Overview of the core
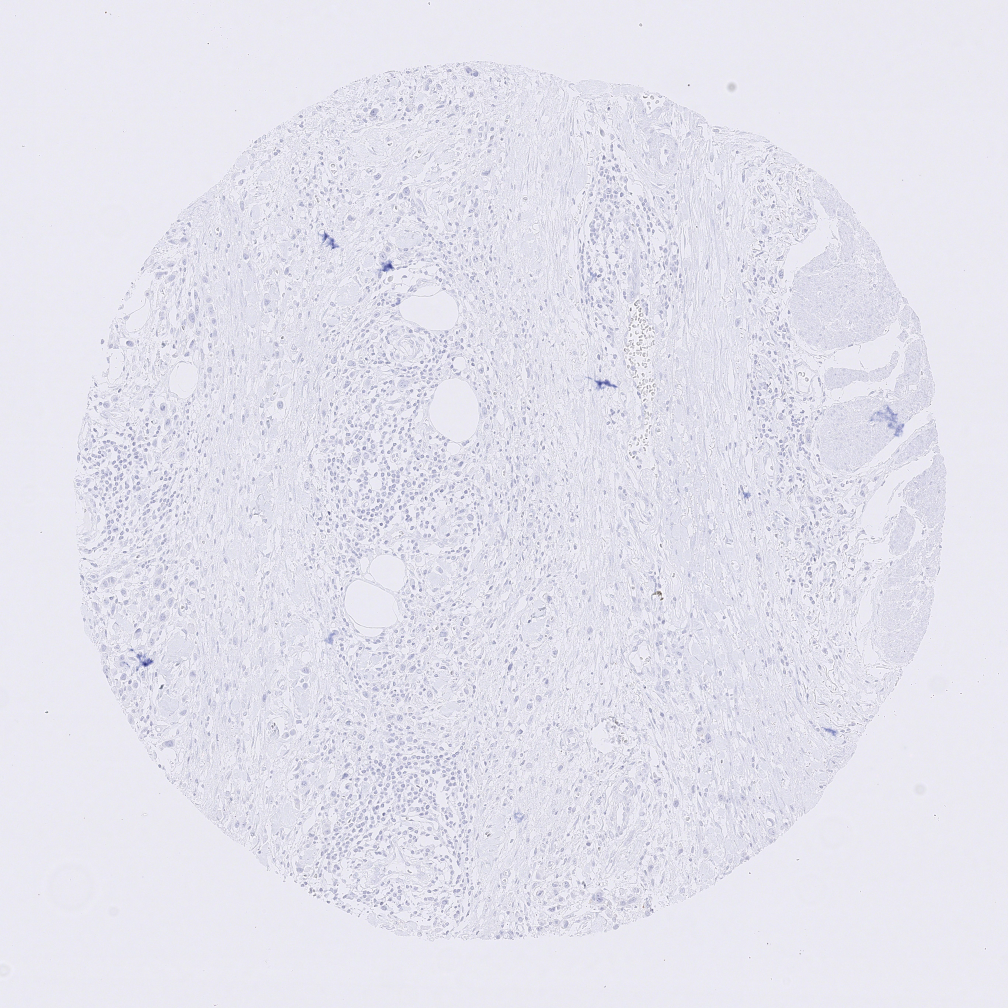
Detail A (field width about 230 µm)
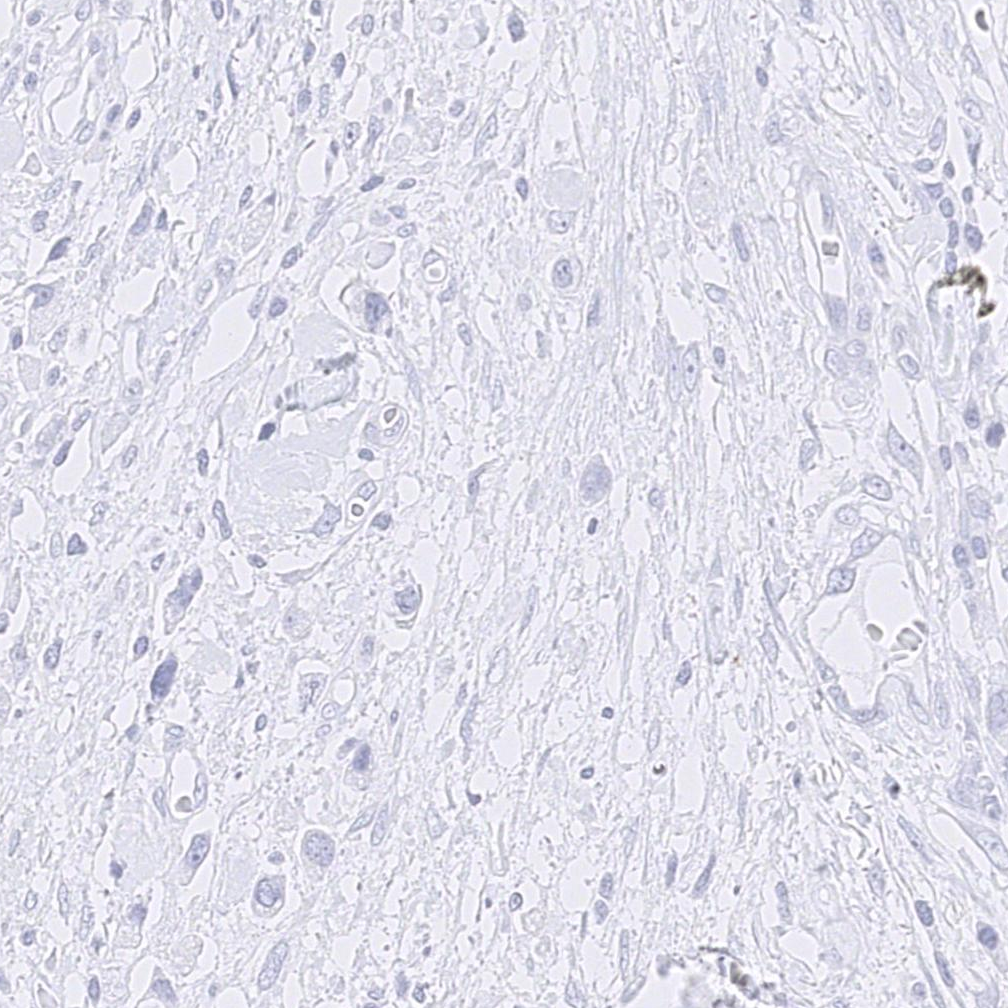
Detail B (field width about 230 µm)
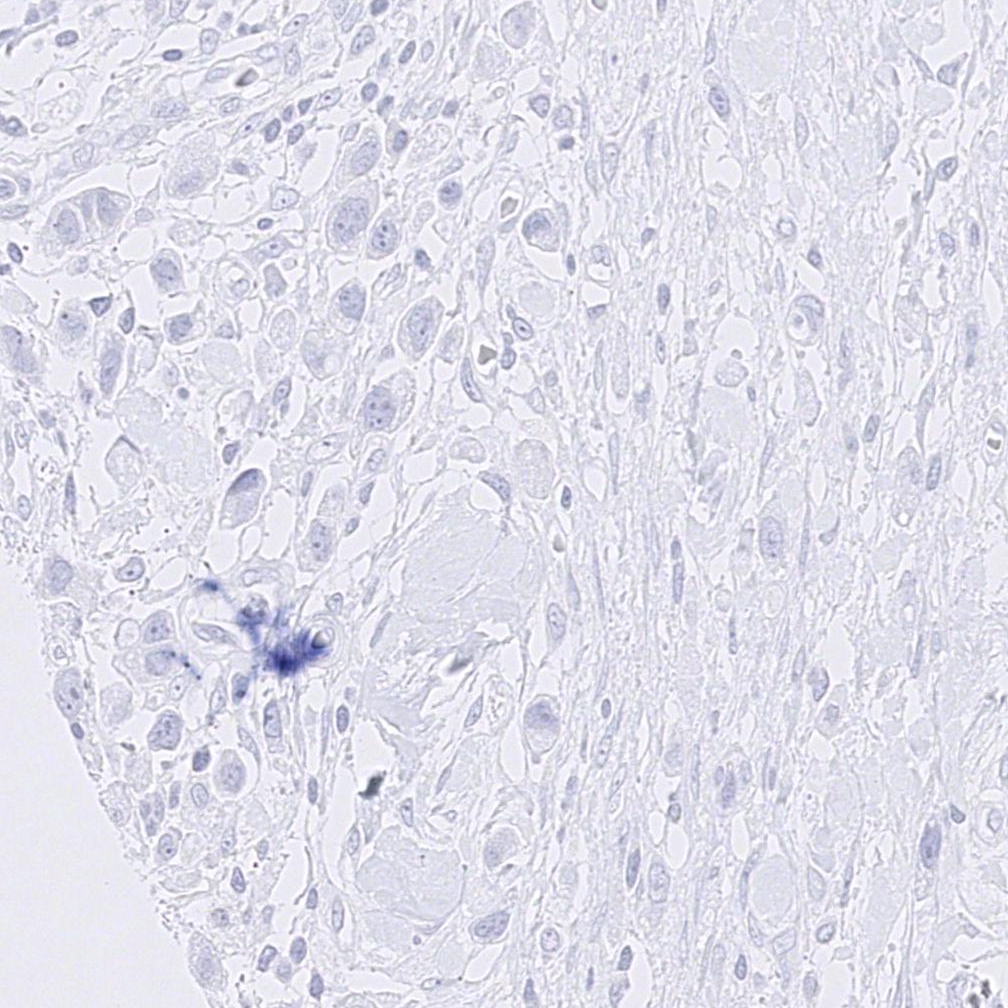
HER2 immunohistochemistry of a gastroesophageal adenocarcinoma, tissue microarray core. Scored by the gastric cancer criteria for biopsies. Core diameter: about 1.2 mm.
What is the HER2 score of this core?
Score 0, which is negative.